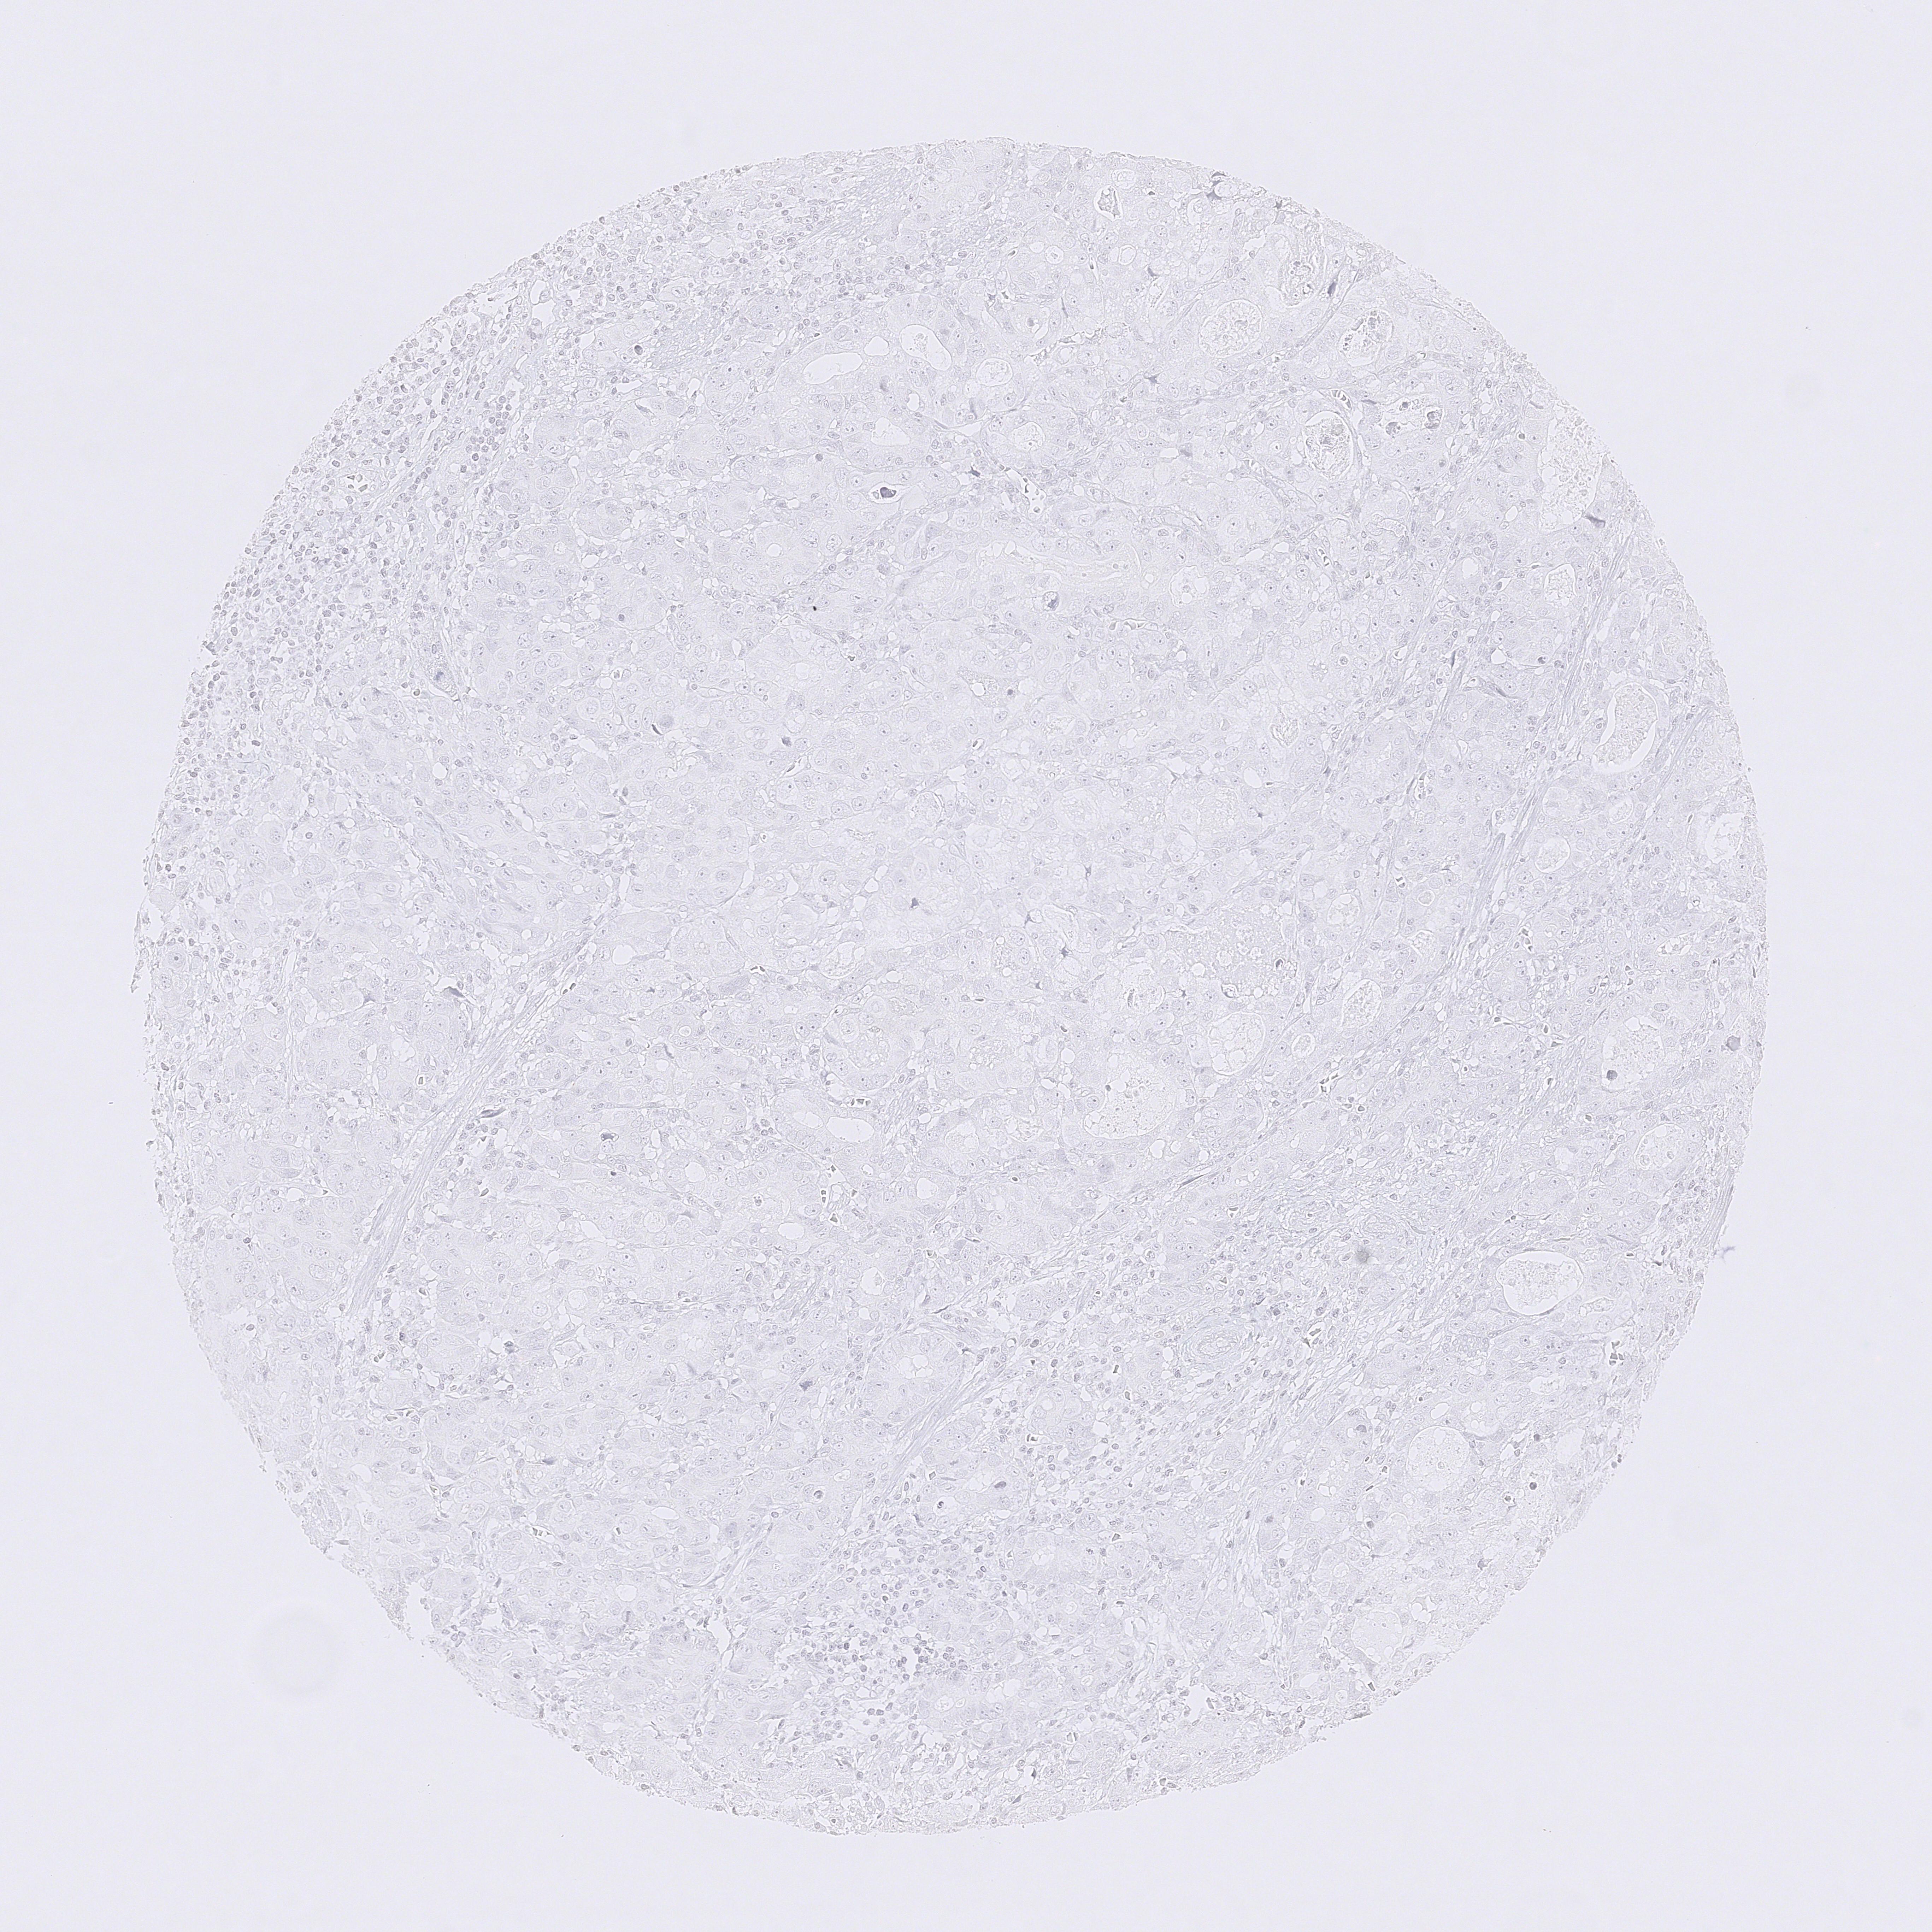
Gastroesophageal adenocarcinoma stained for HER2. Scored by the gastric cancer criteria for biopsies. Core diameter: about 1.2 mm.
HER2 IHC score: 0
Interpretation: negative